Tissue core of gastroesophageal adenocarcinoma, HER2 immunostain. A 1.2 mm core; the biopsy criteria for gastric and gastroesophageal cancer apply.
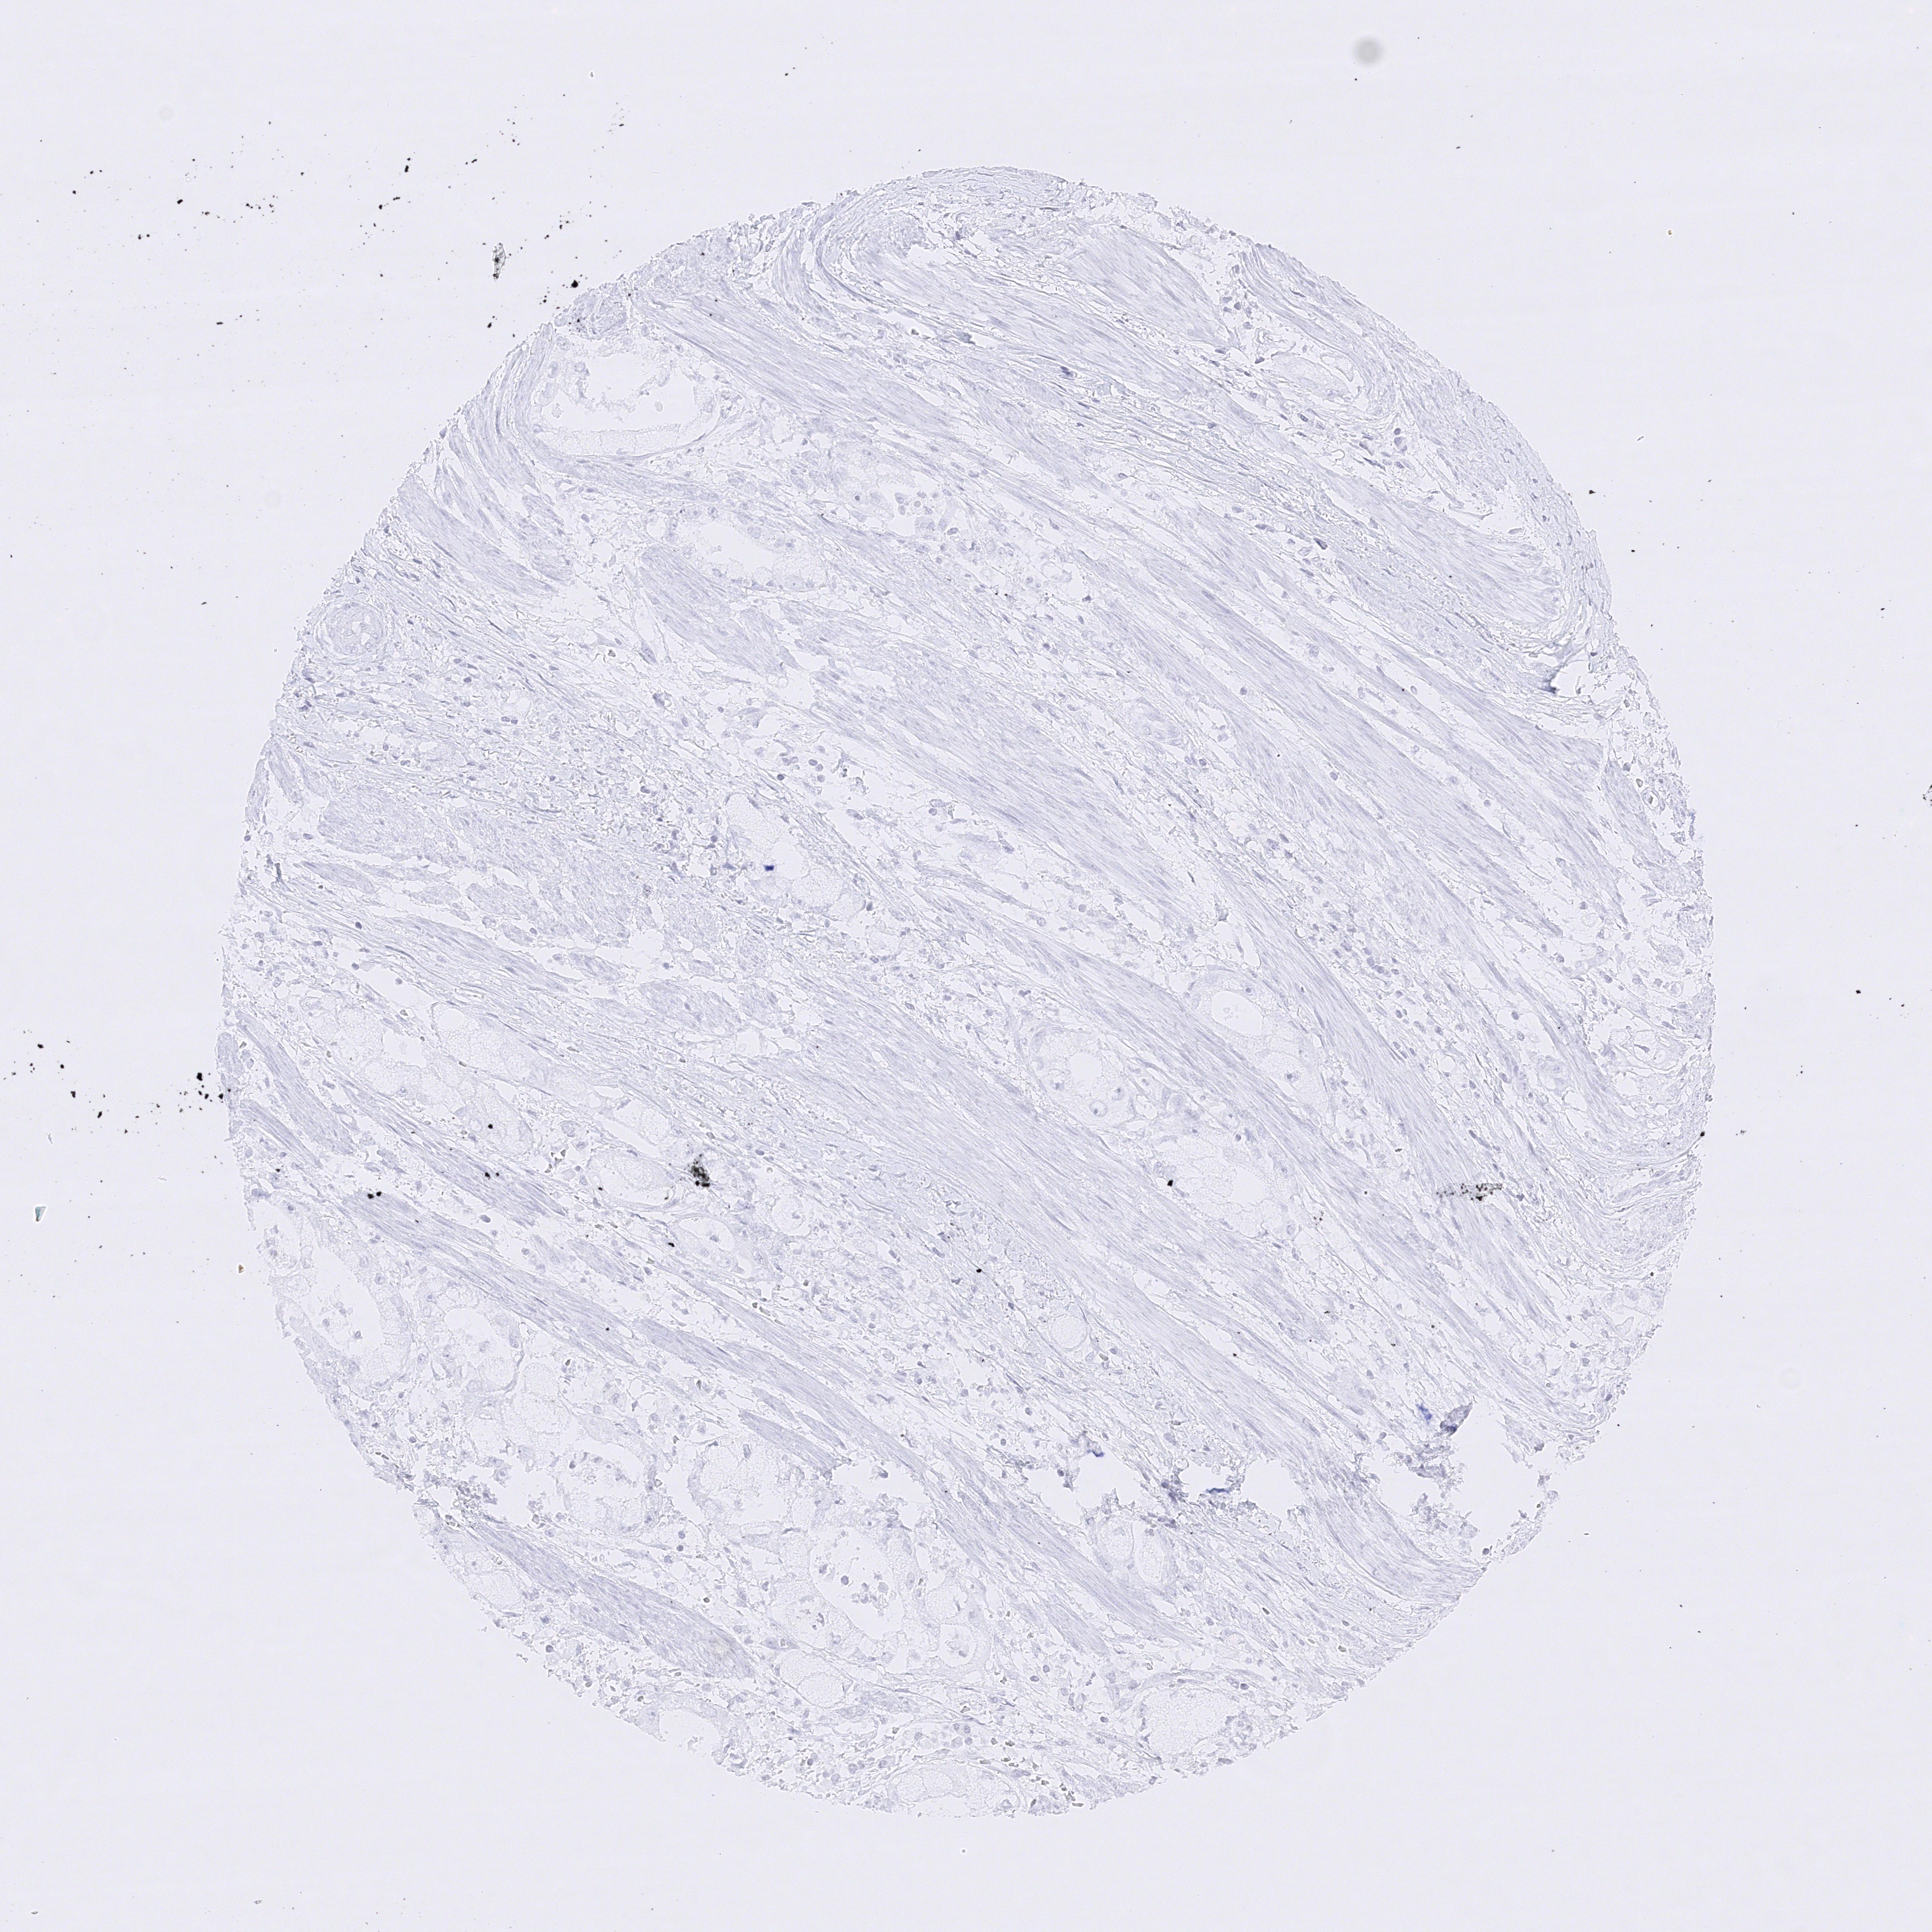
HER2 IHC score 0, negative.